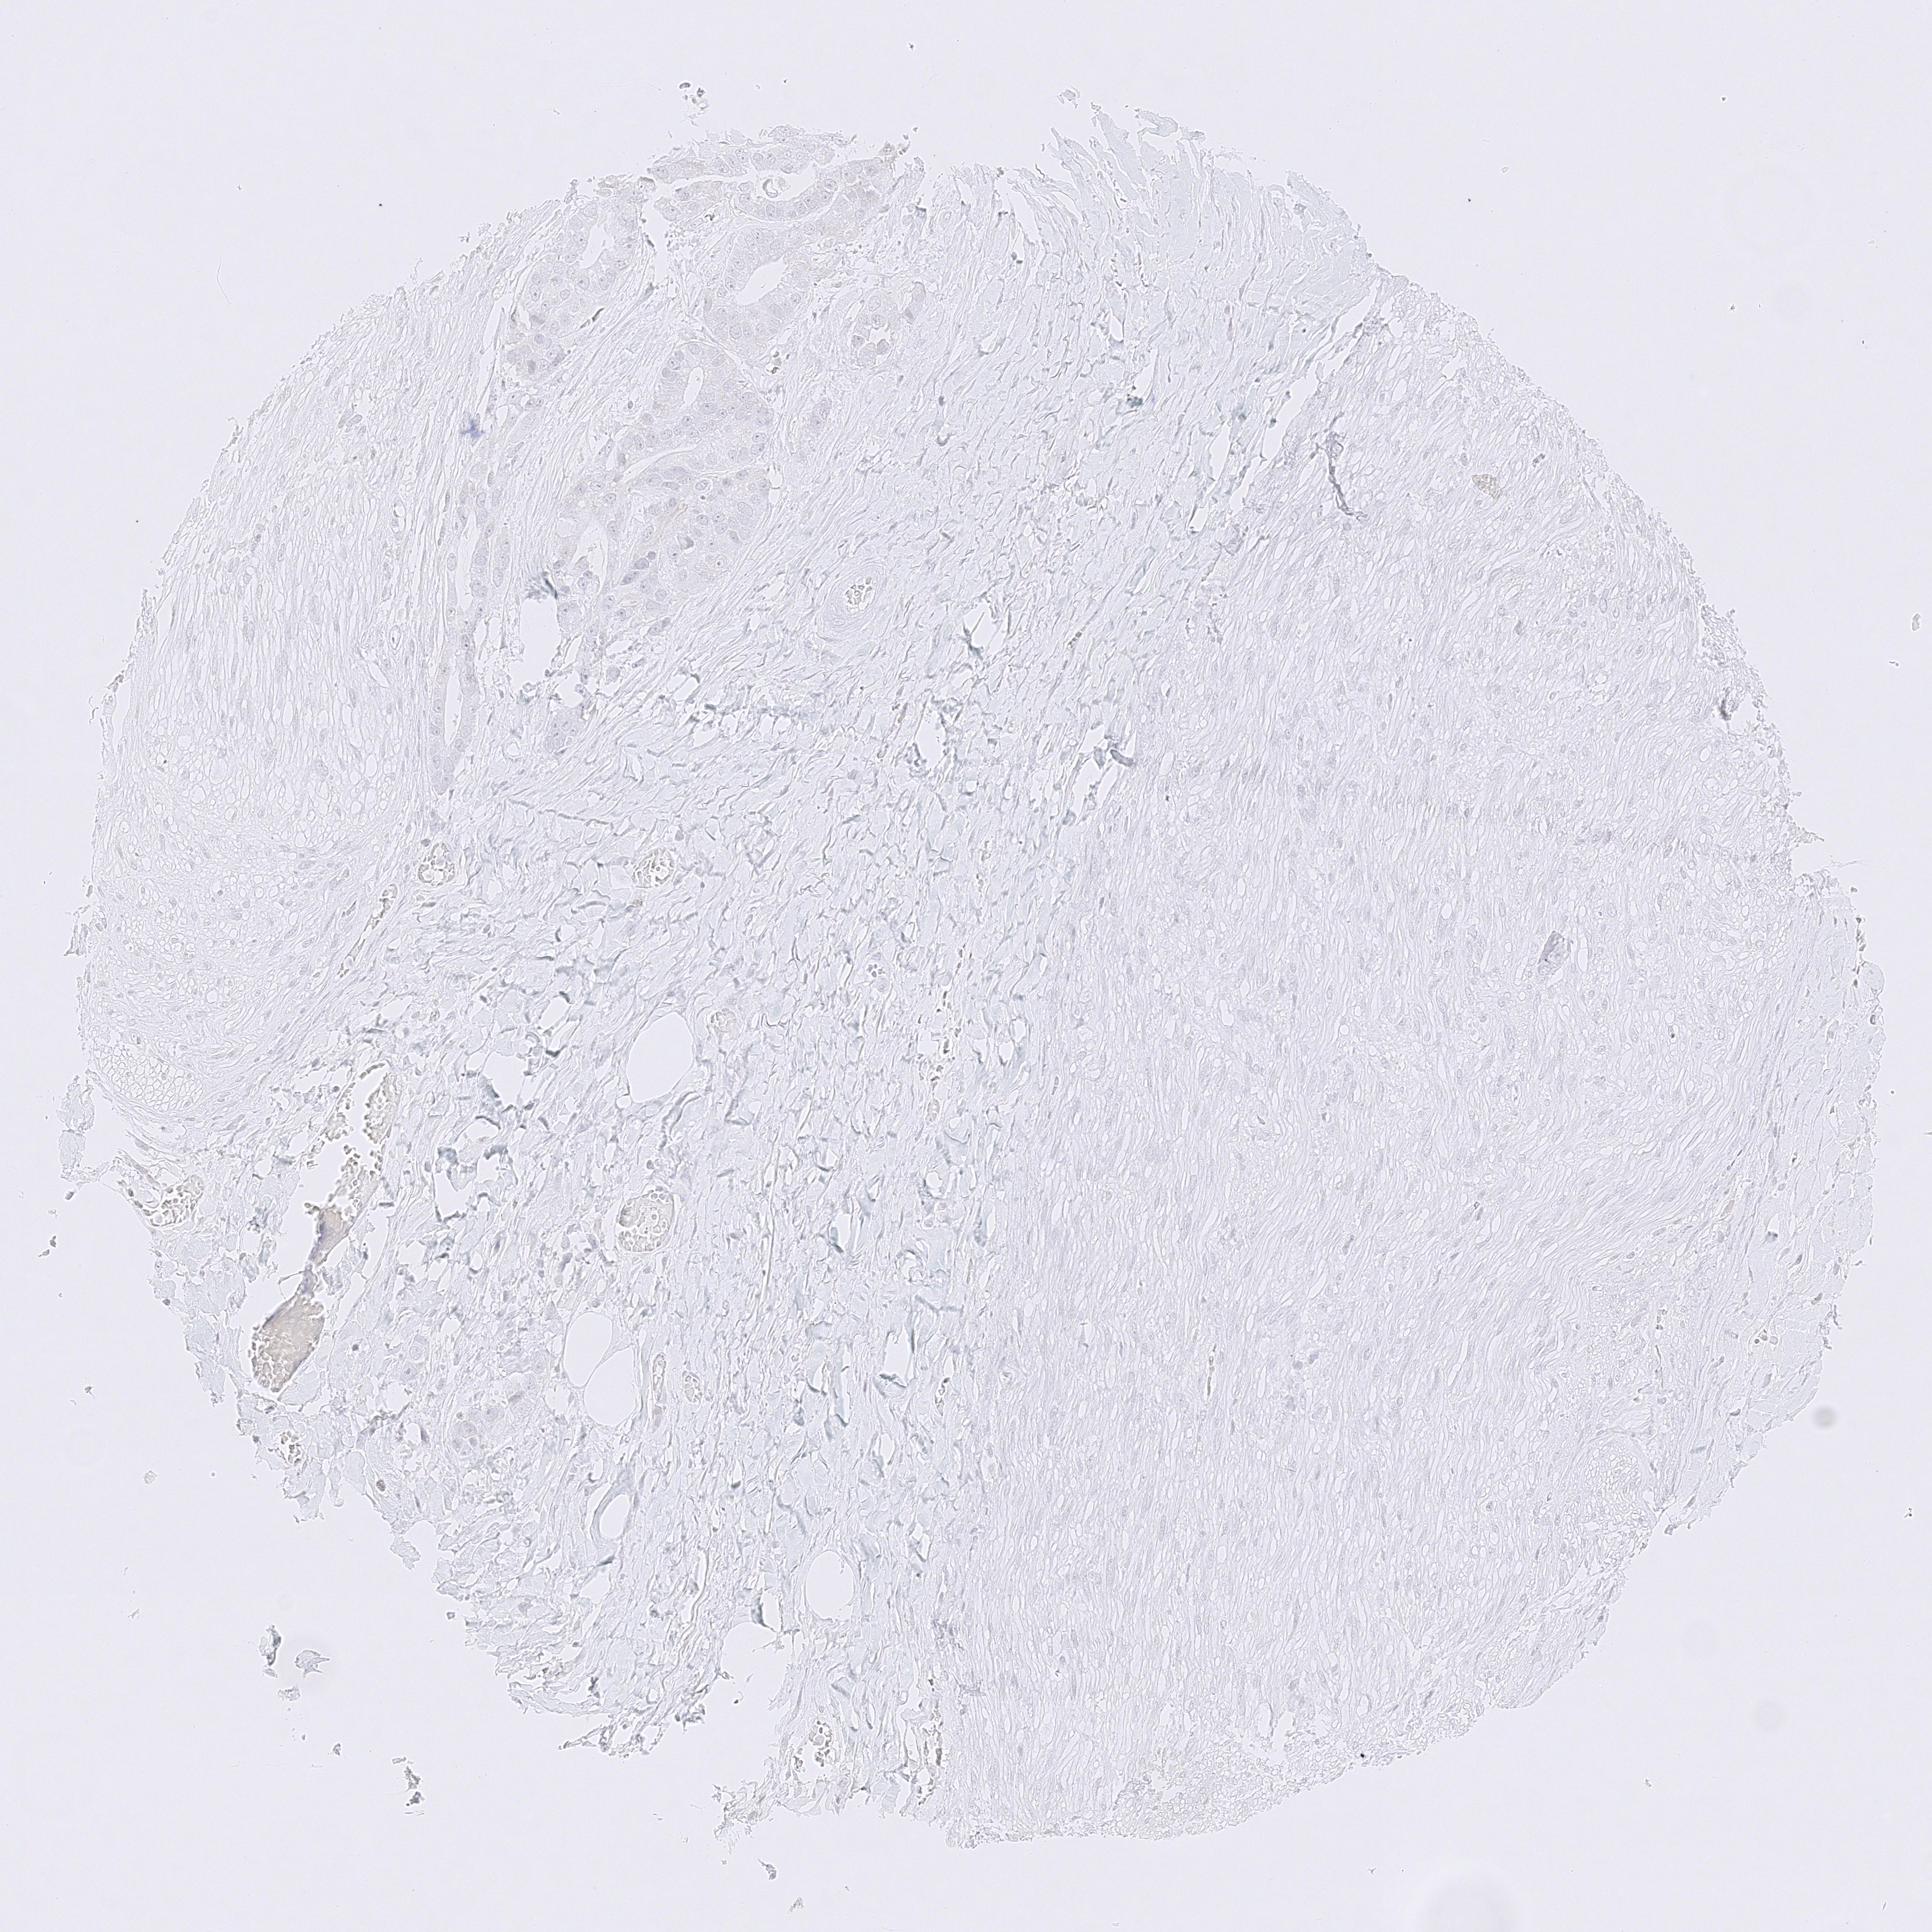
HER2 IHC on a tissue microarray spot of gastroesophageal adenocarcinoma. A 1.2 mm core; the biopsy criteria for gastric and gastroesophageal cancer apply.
HER2 IHC score: 0
Interpretation: negative